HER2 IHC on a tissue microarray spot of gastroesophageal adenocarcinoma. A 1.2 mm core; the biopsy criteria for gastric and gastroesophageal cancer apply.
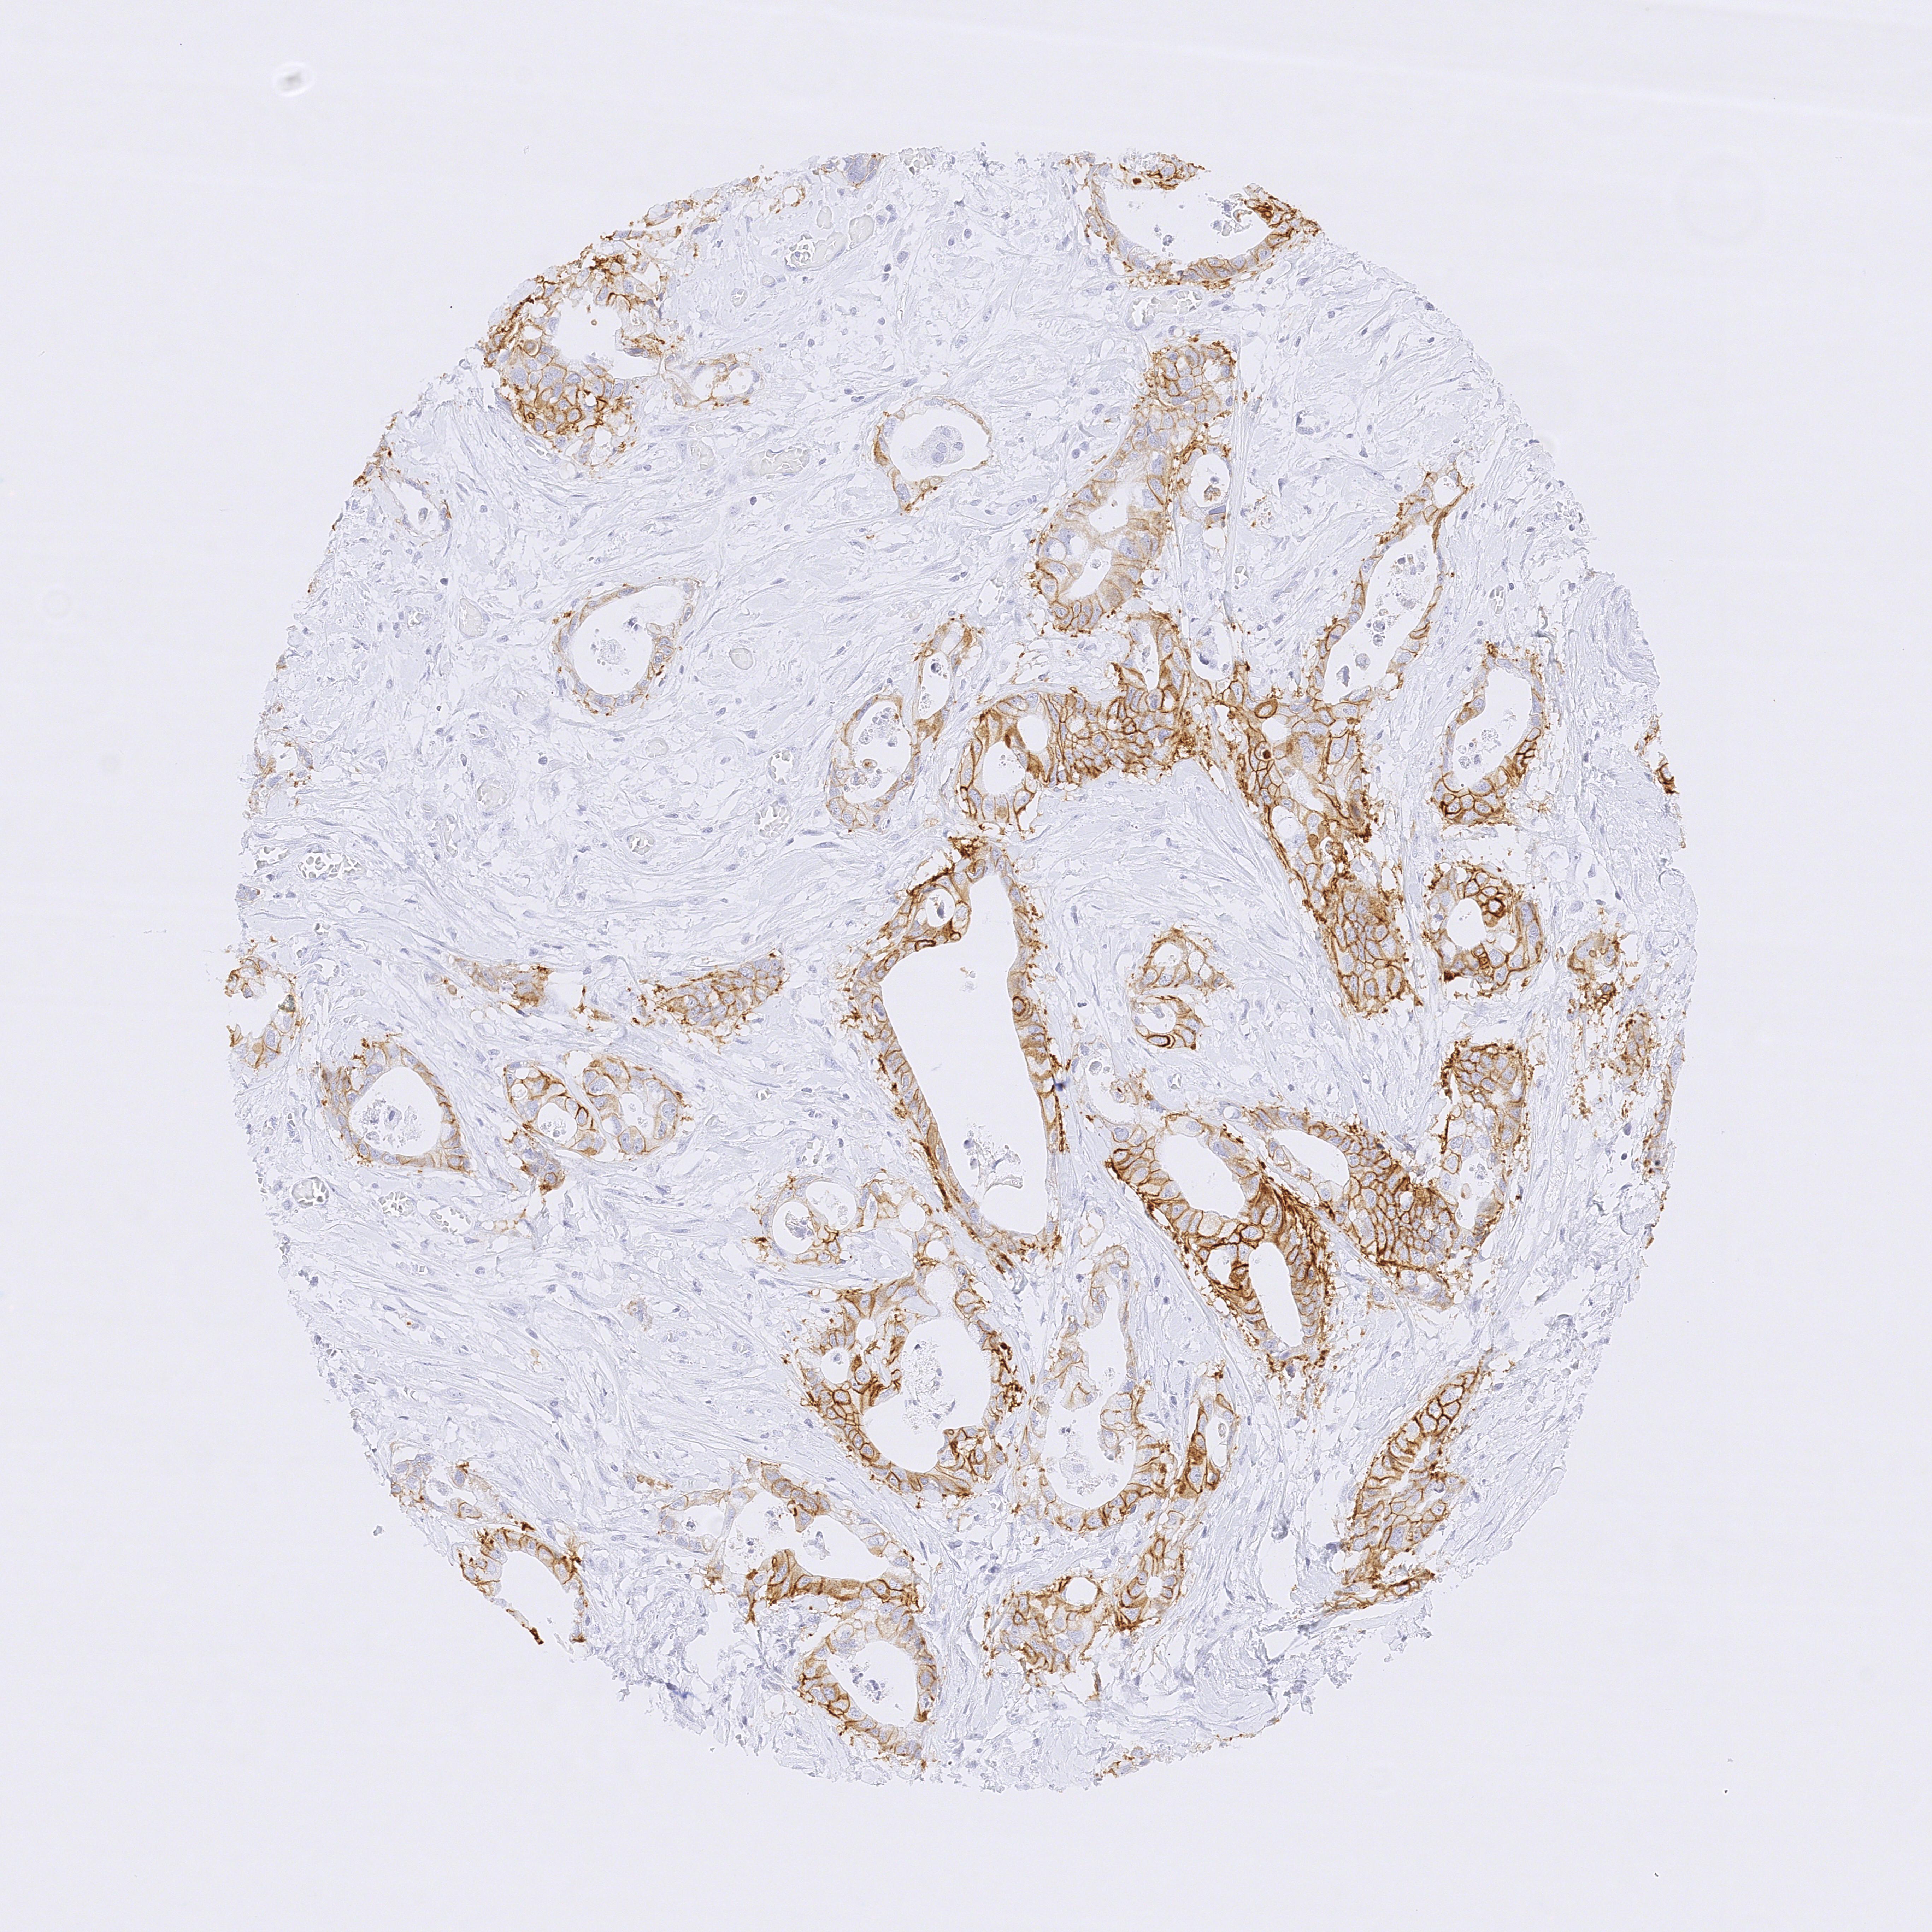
Positive for HER2 by immunohistochemistry (score 3+).